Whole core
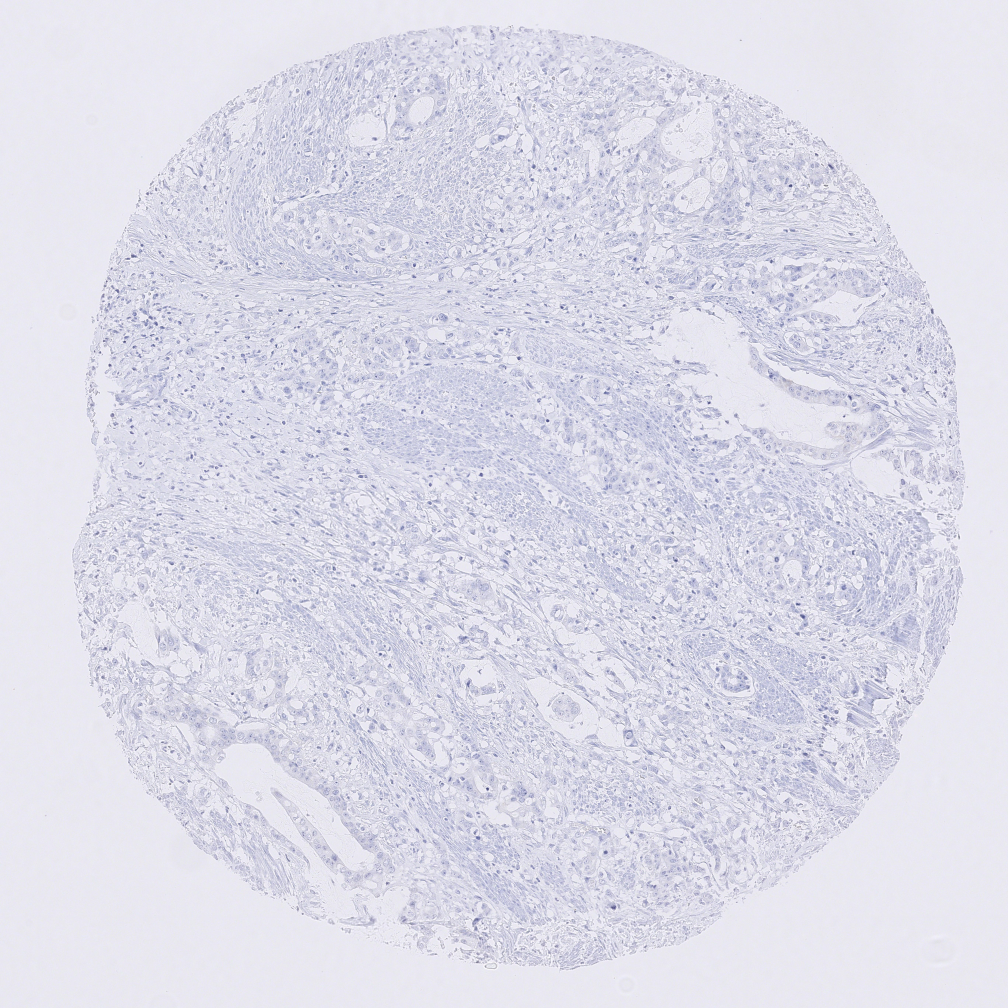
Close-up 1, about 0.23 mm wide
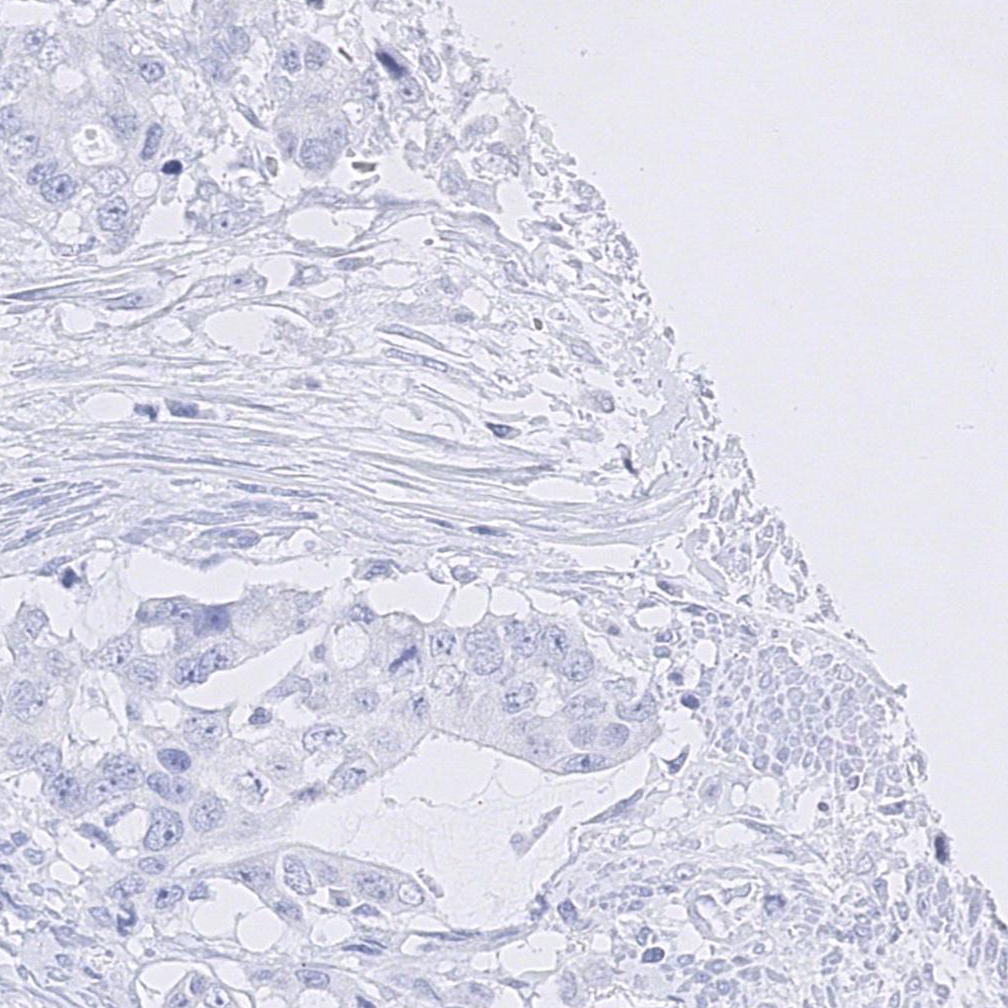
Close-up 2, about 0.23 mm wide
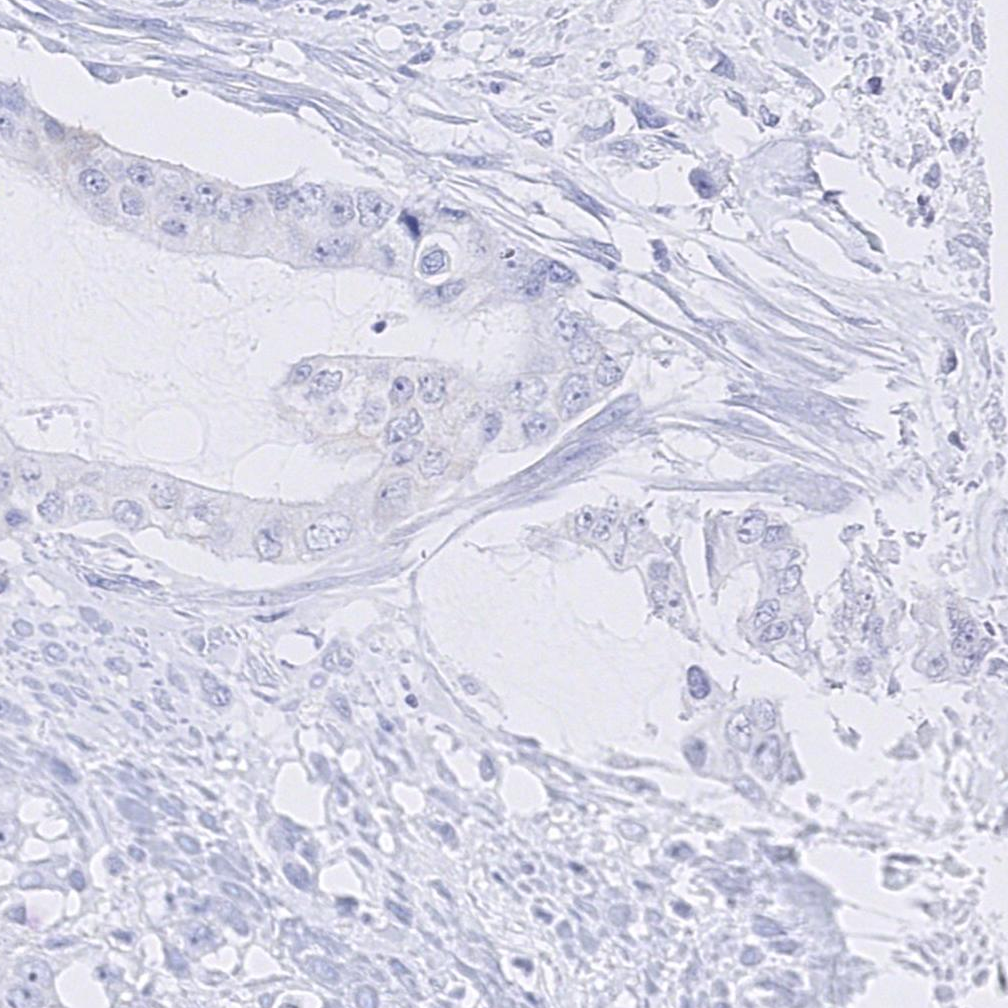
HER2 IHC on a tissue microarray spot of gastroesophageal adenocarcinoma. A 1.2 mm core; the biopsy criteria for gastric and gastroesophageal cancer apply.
HER2 score: 0
Interpretation: negative